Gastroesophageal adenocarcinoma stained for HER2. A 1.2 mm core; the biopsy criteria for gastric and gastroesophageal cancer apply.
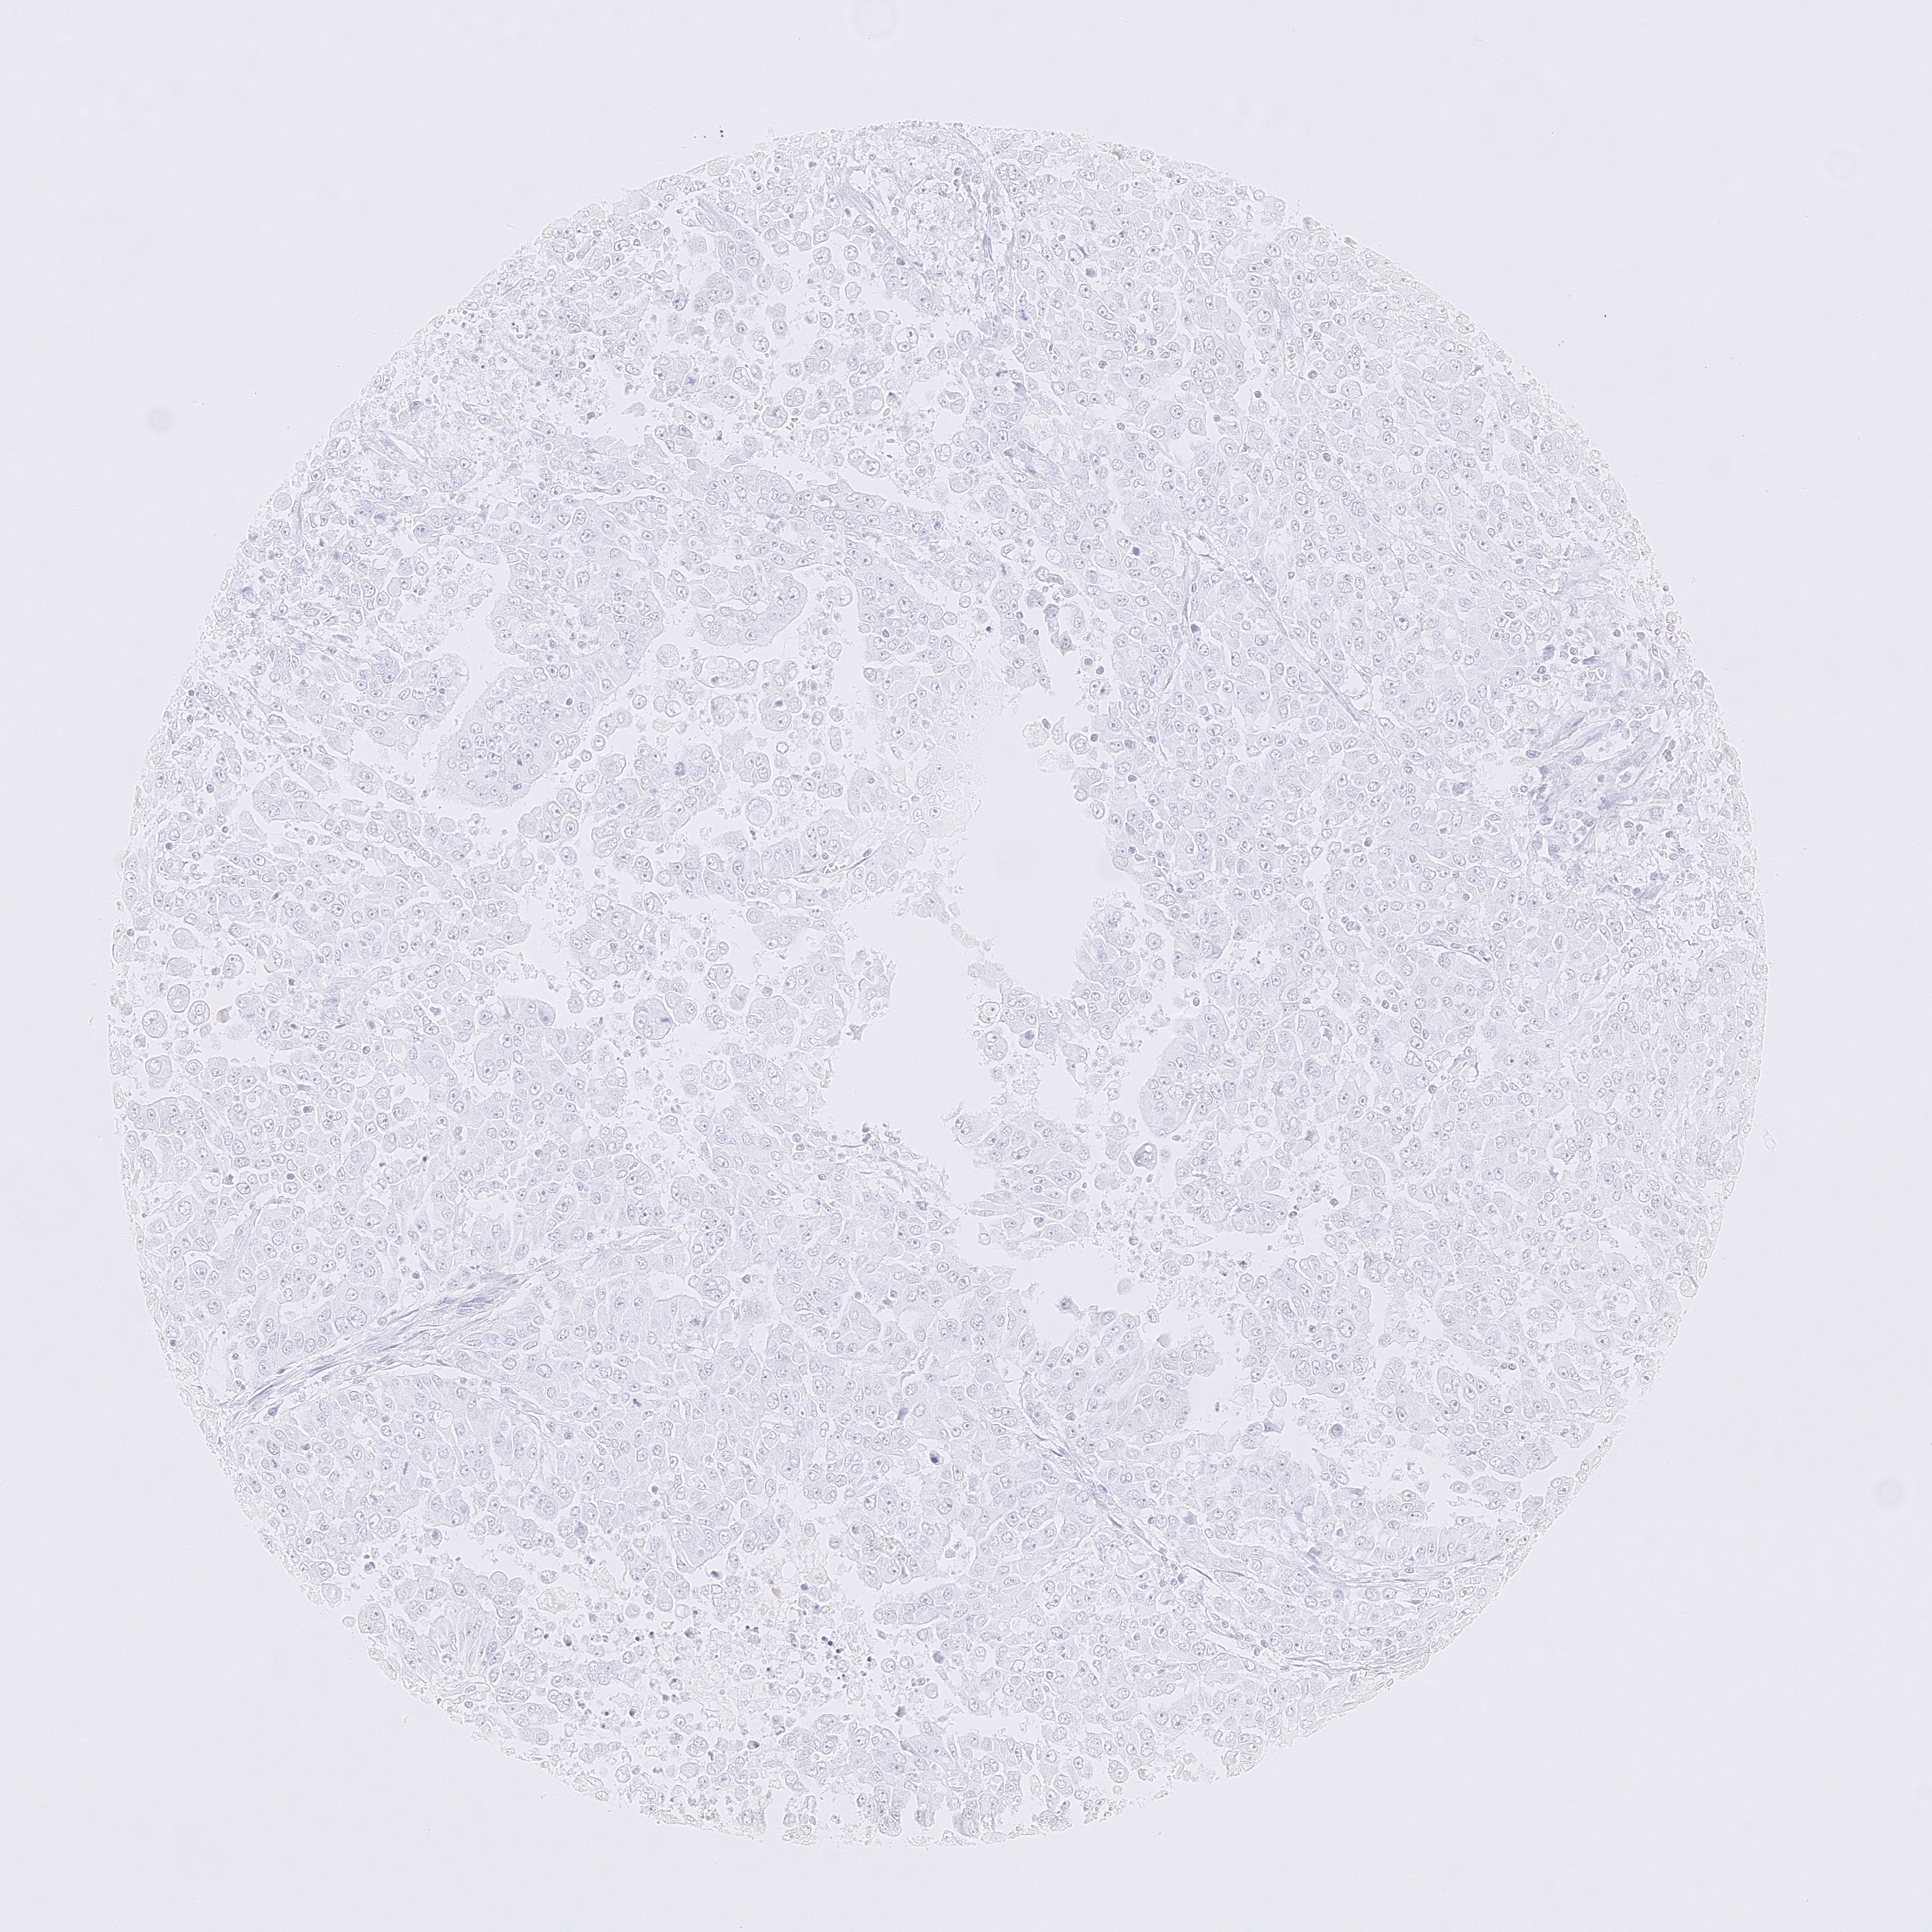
HER2 IHC score: 0
Interpretation: negative